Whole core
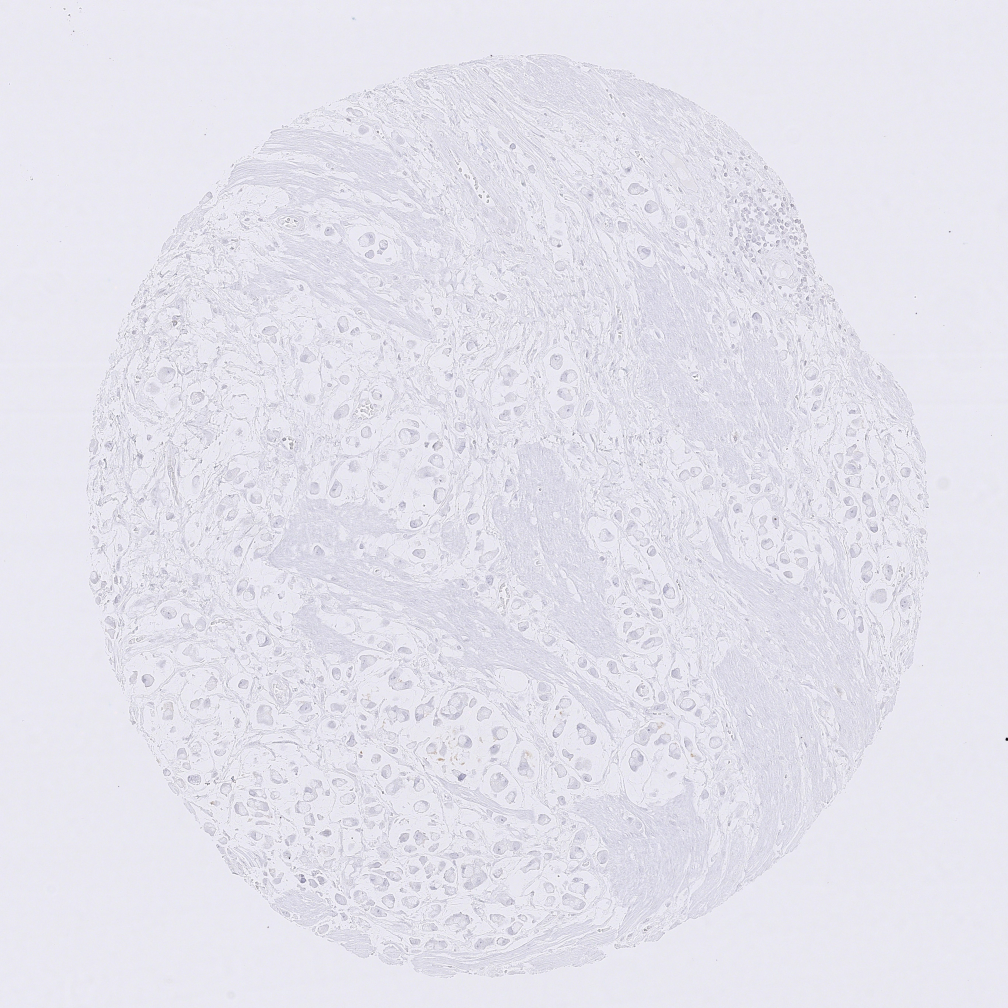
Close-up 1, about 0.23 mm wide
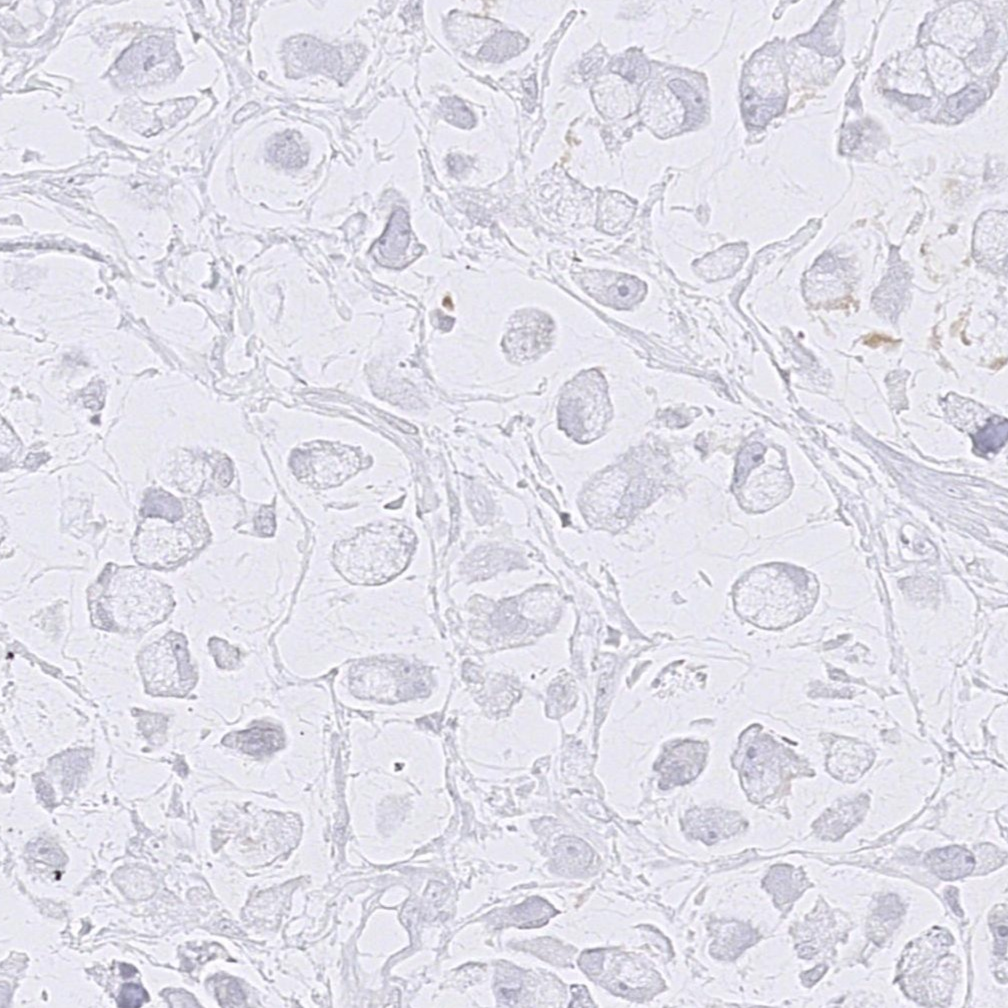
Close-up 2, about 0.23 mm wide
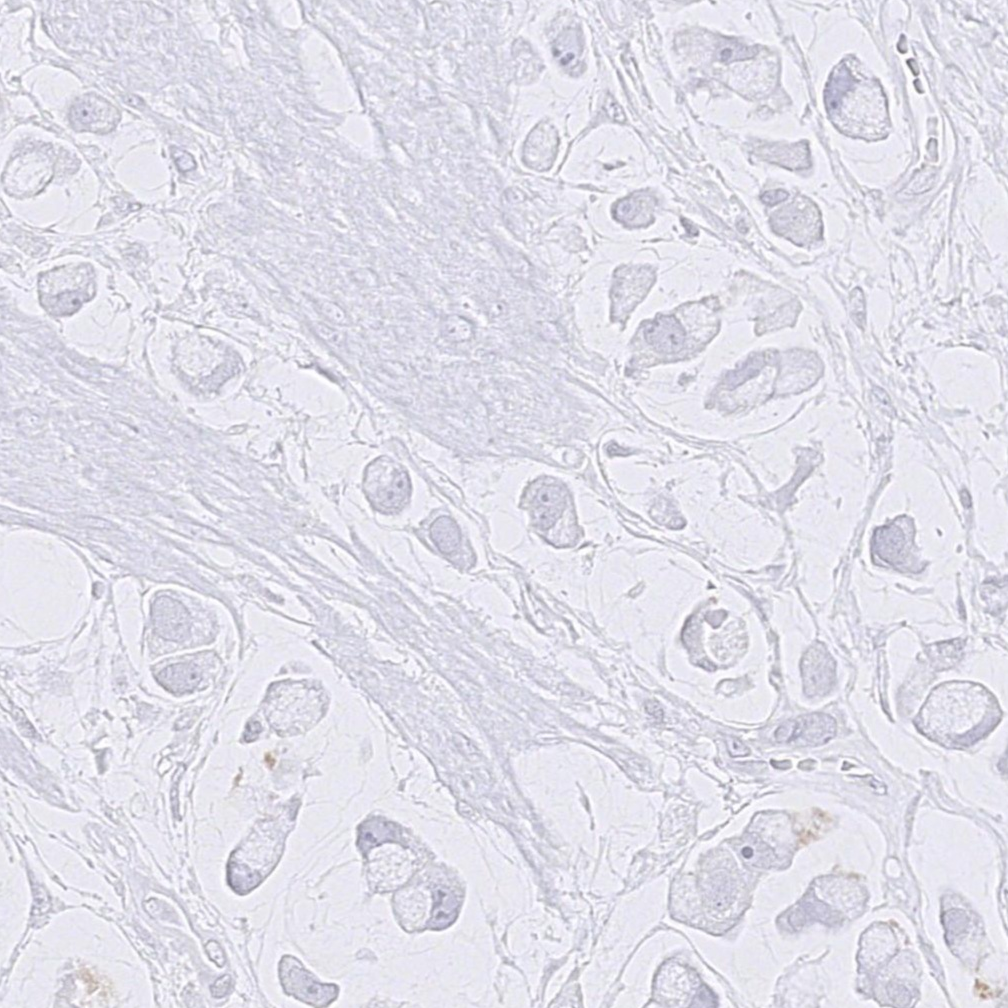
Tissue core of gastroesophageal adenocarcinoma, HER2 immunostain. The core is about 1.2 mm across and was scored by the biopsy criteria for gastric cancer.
Negative for HER2 by immunohistochemistry (score 0).